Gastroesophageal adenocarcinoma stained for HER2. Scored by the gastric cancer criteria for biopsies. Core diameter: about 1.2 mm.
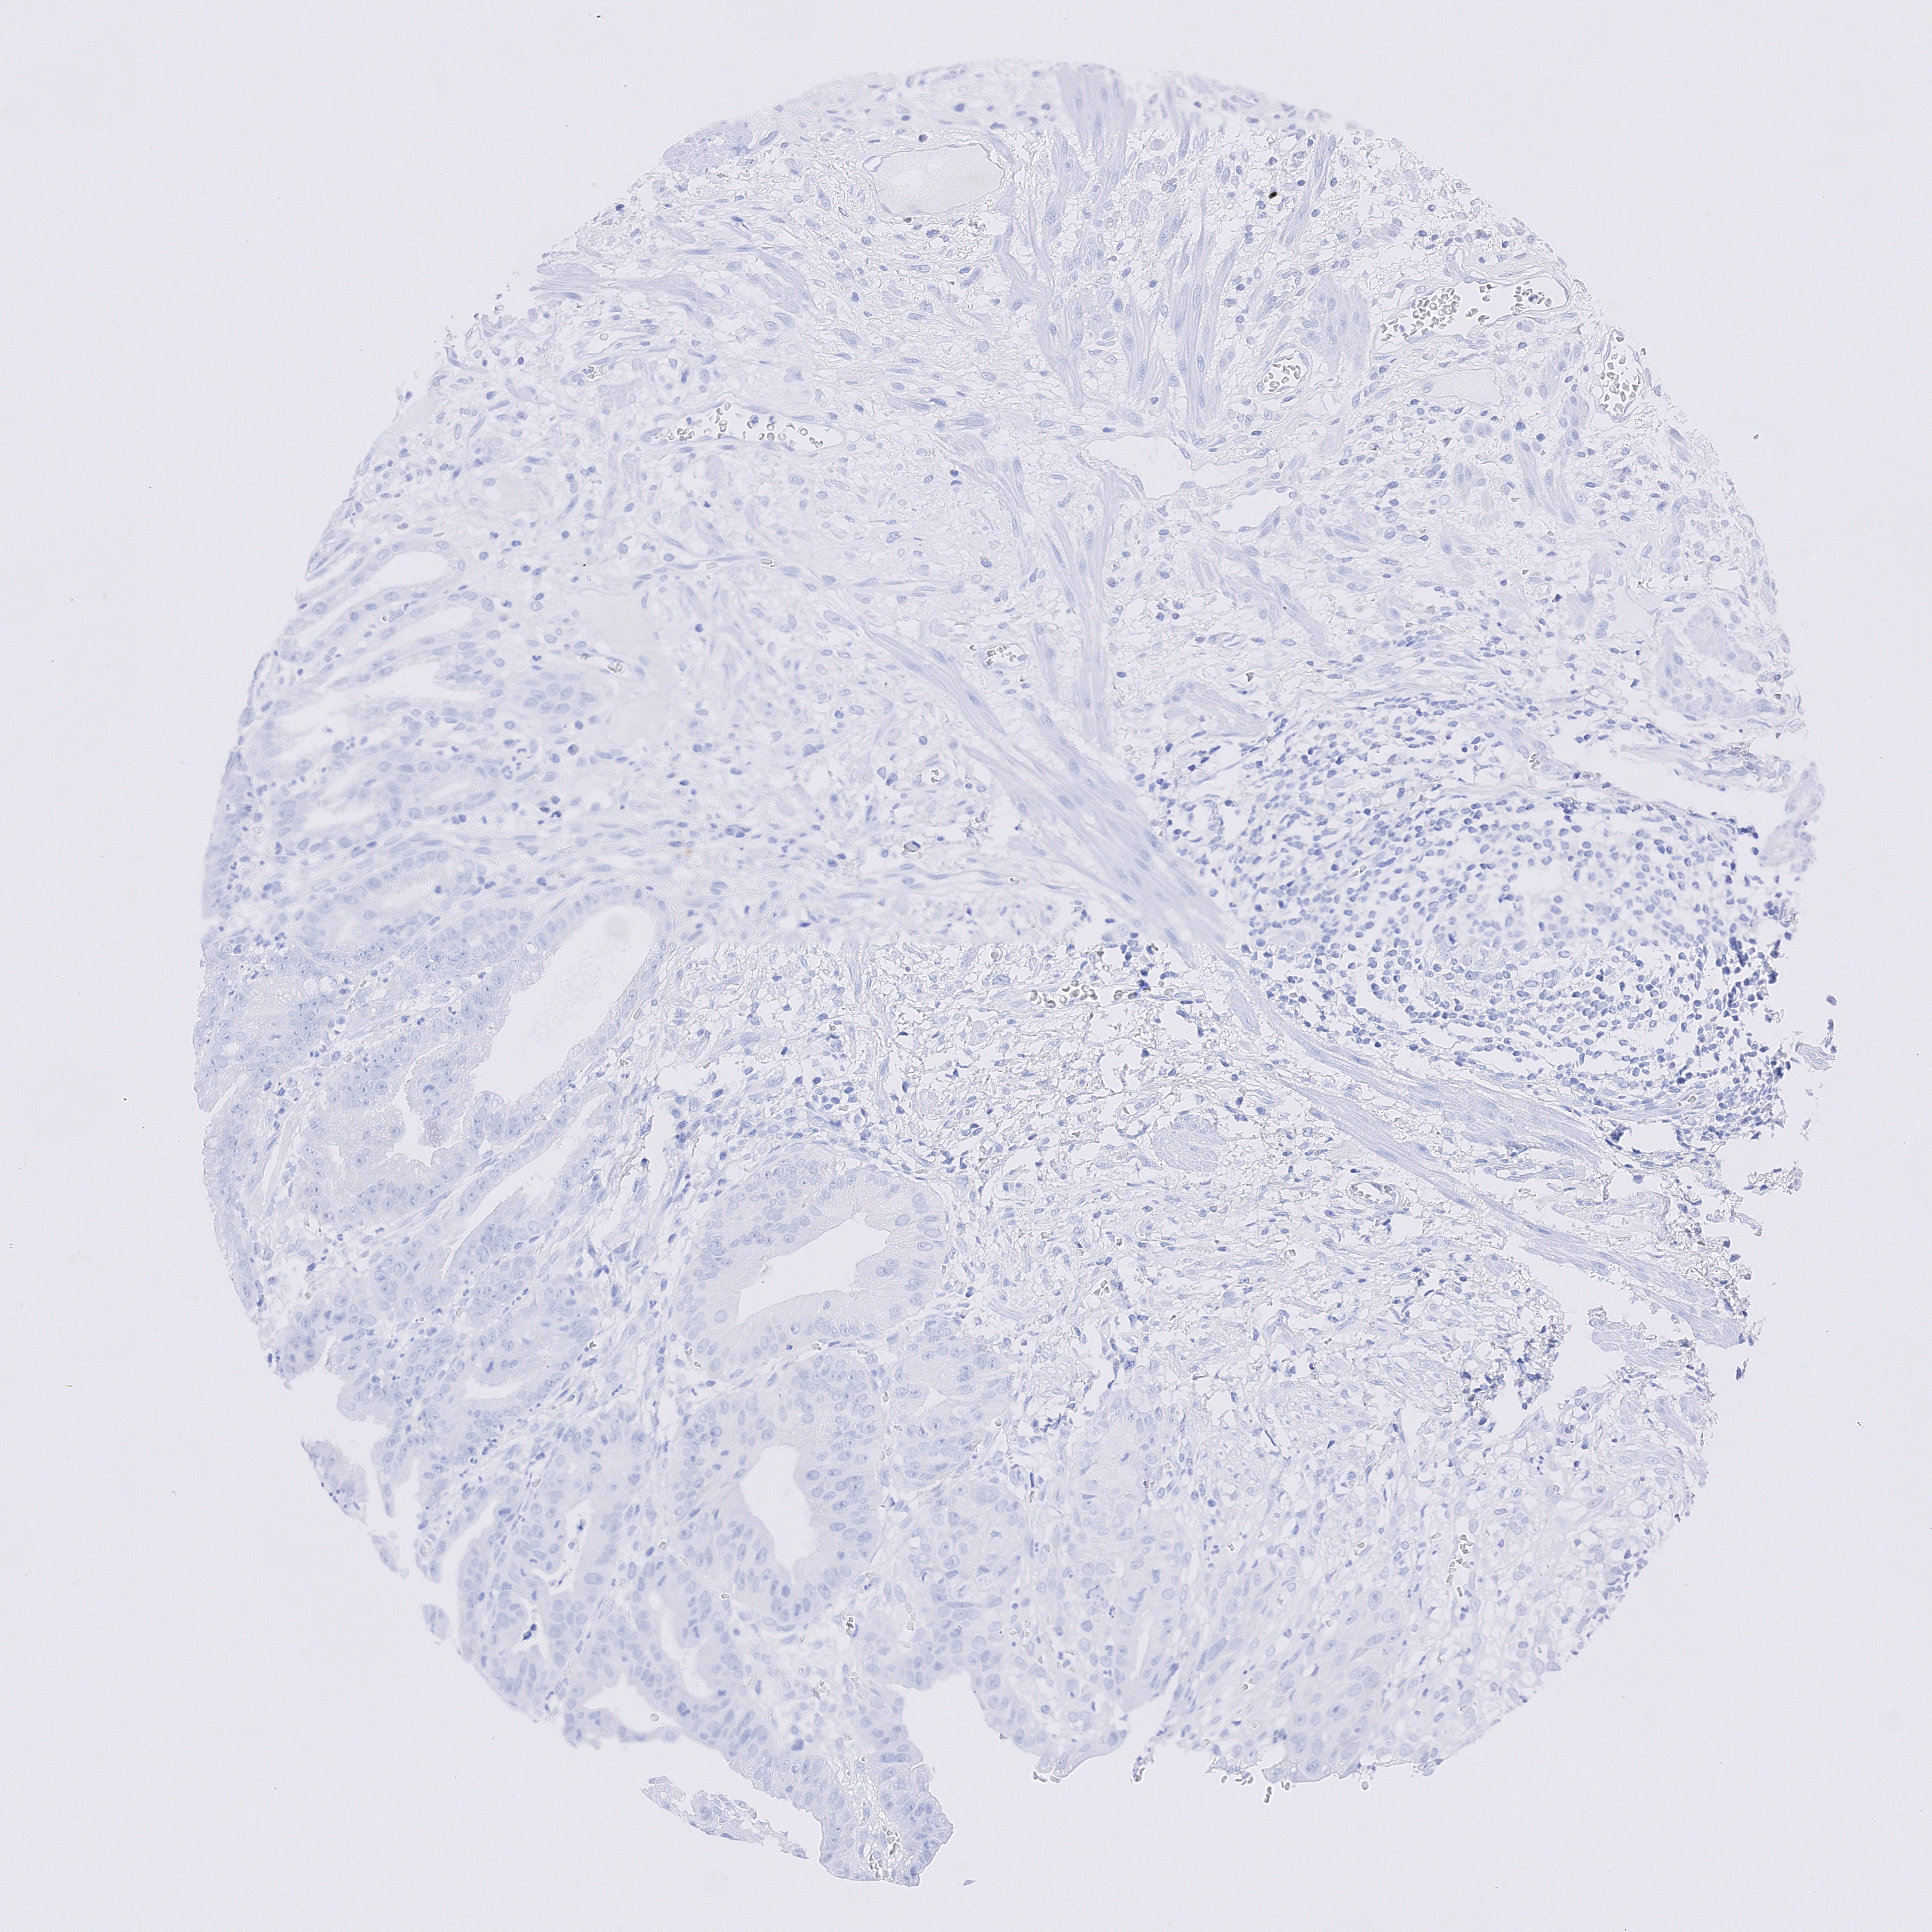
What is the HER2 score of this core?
IHC score: 0 (negative).